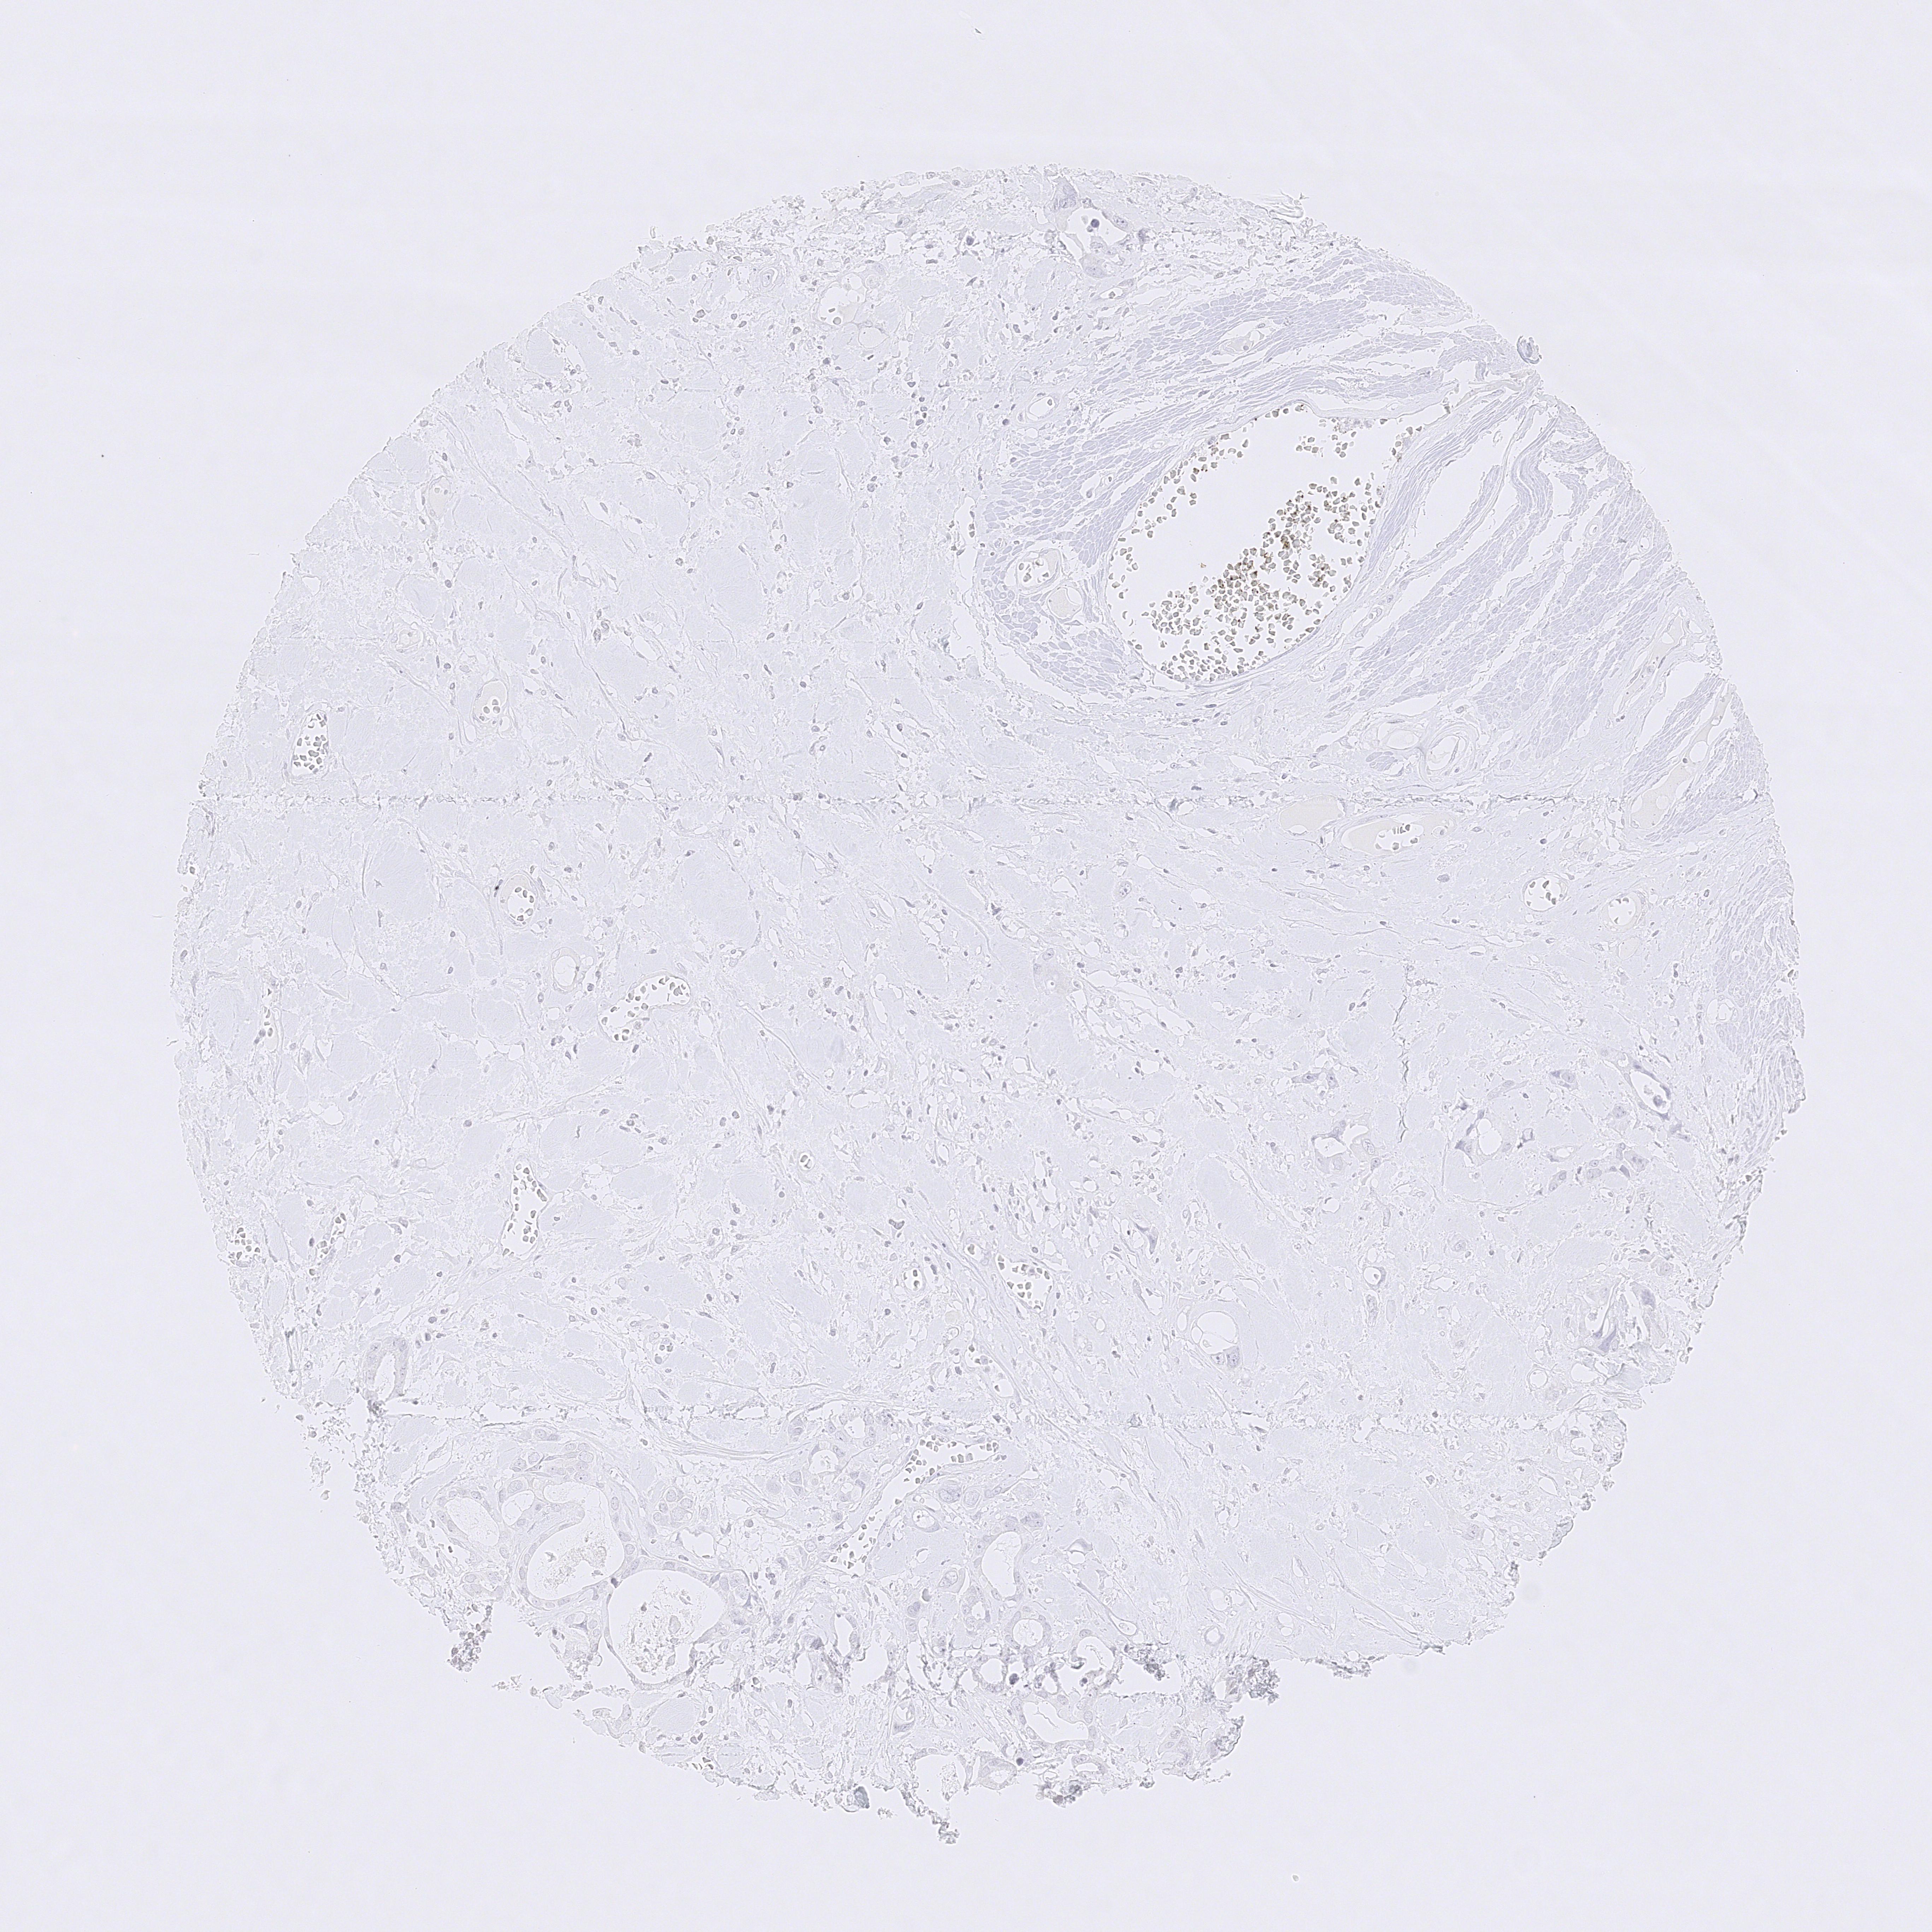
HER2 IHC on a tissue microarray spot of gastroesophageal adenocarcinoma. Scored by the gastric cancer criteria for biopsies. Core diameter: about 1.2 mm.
HER2 score 0, negative.